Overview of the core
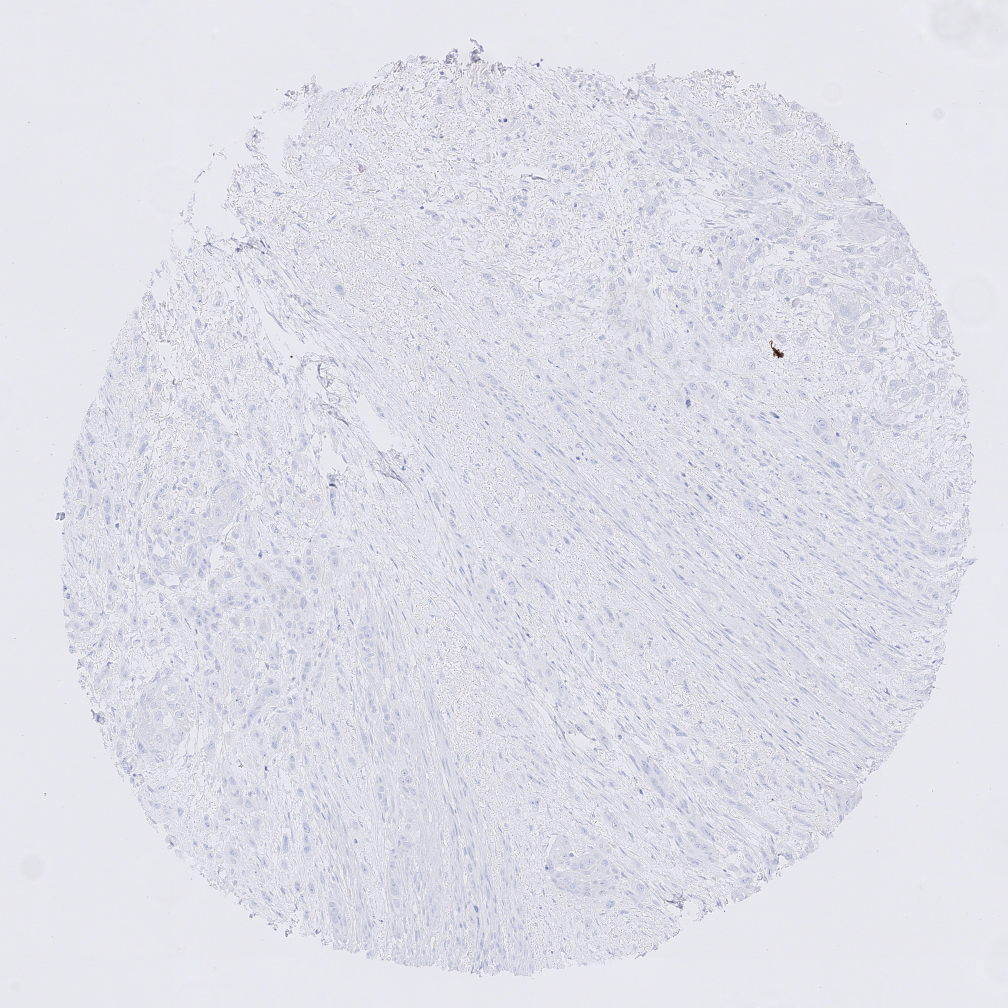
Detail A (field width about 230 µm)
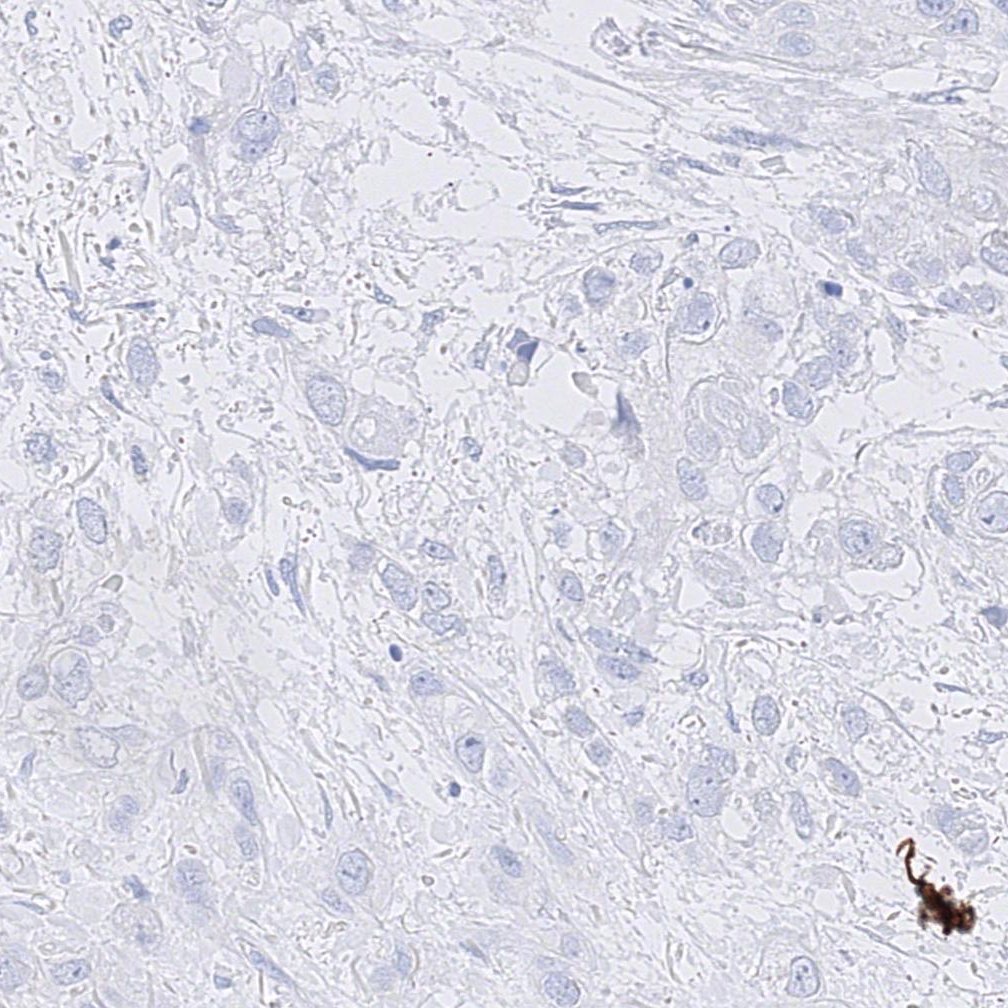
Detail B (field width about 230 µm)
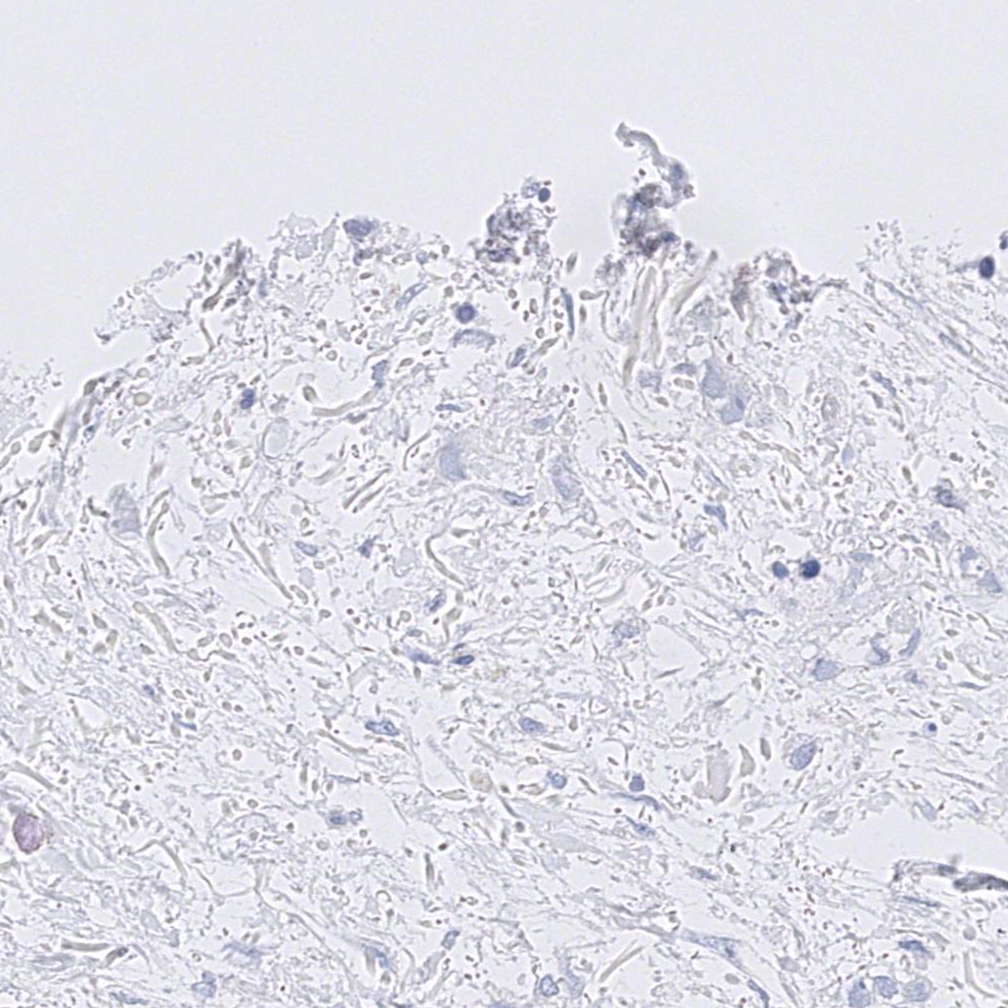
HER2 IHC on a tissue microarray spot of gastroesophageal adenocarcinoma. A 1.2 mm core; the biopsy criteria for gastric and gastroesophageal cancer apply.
The core is HER2-negative.